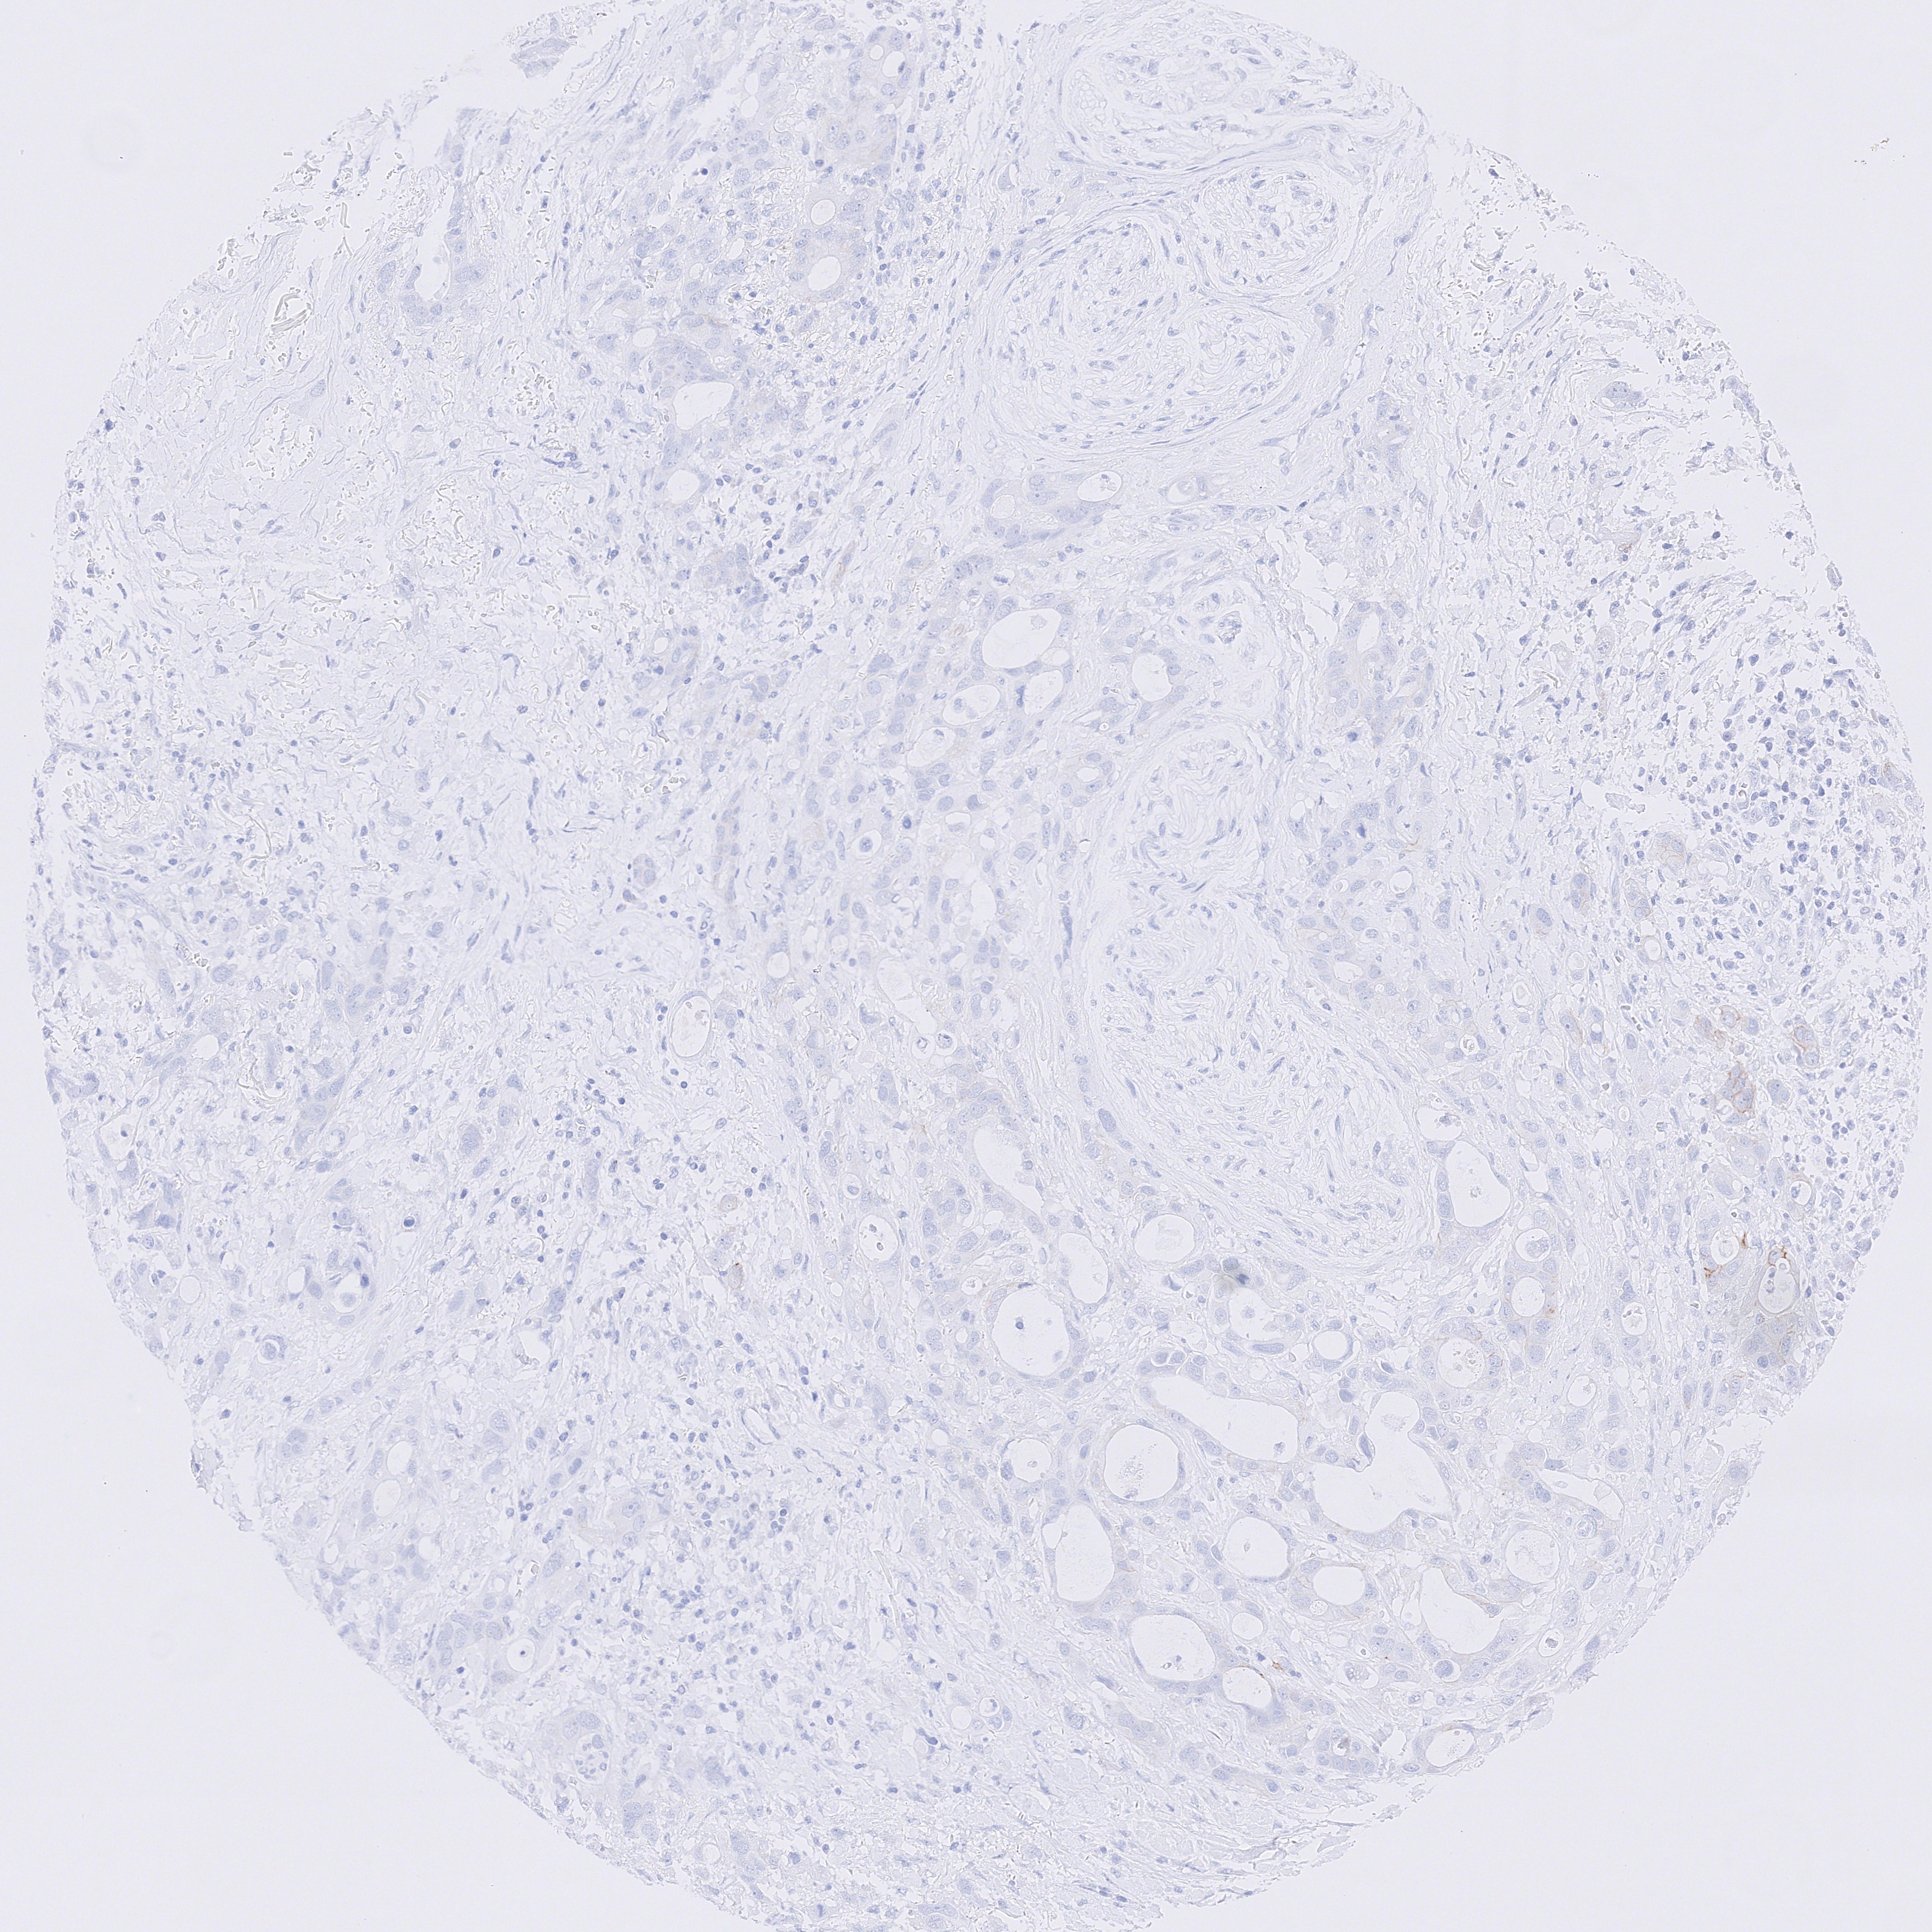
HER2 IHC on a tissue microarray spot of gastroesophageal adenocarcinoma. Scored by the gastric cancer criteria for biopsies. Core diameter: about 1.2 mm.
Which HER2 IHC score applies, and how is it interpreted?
HER2 score 0, defined as no group of 5 or more tumor cells with membrane staining. The result is negative.